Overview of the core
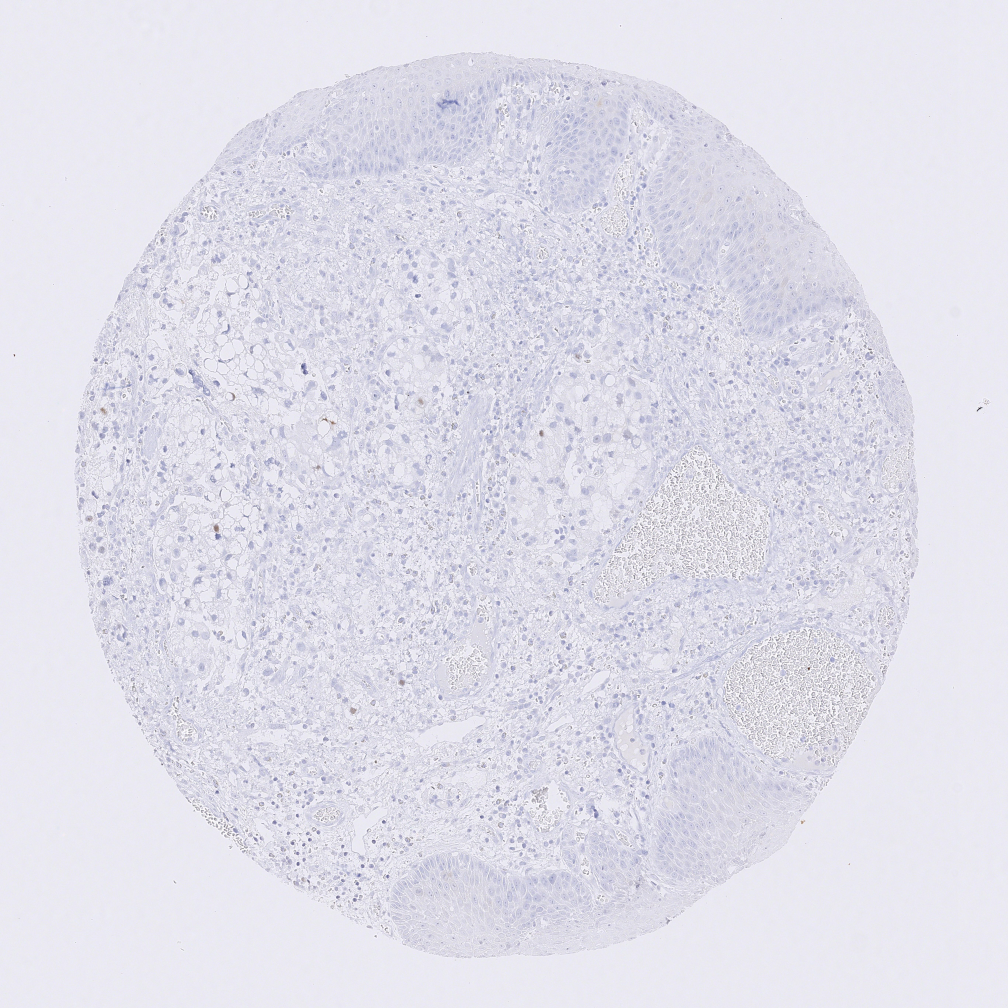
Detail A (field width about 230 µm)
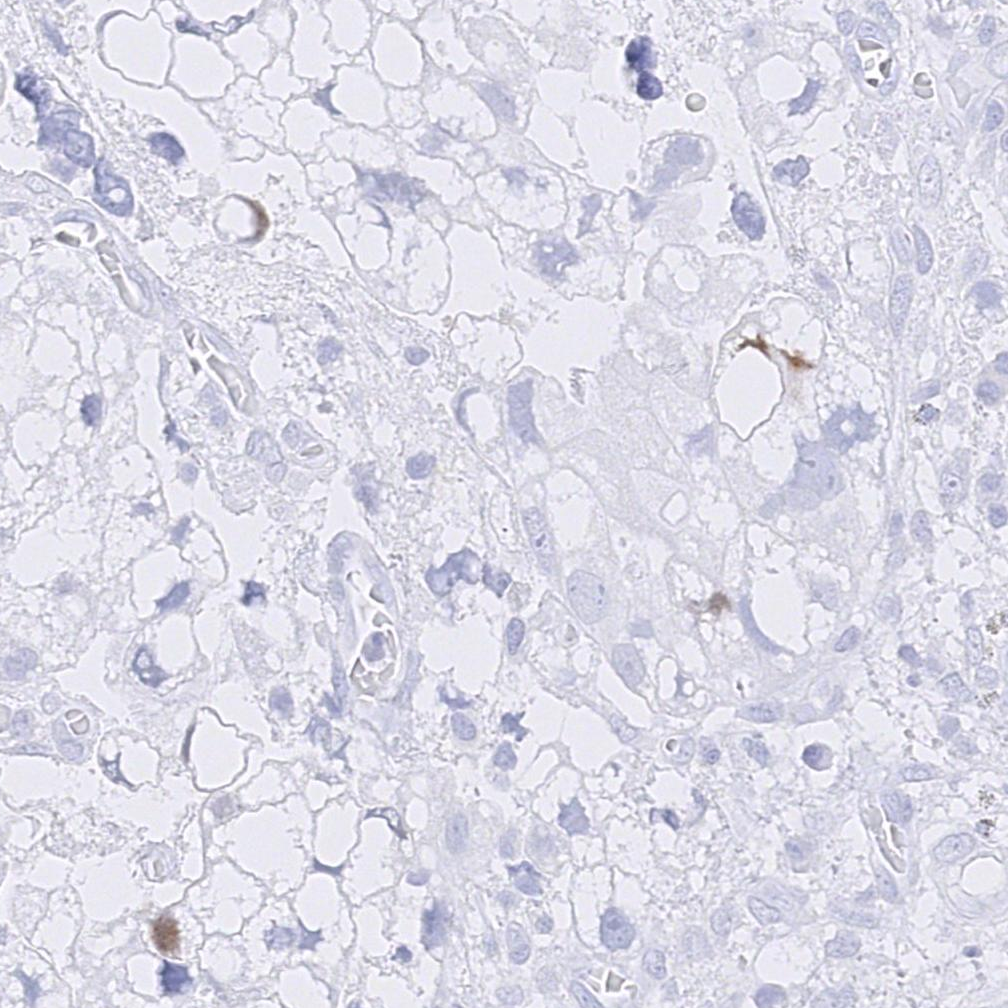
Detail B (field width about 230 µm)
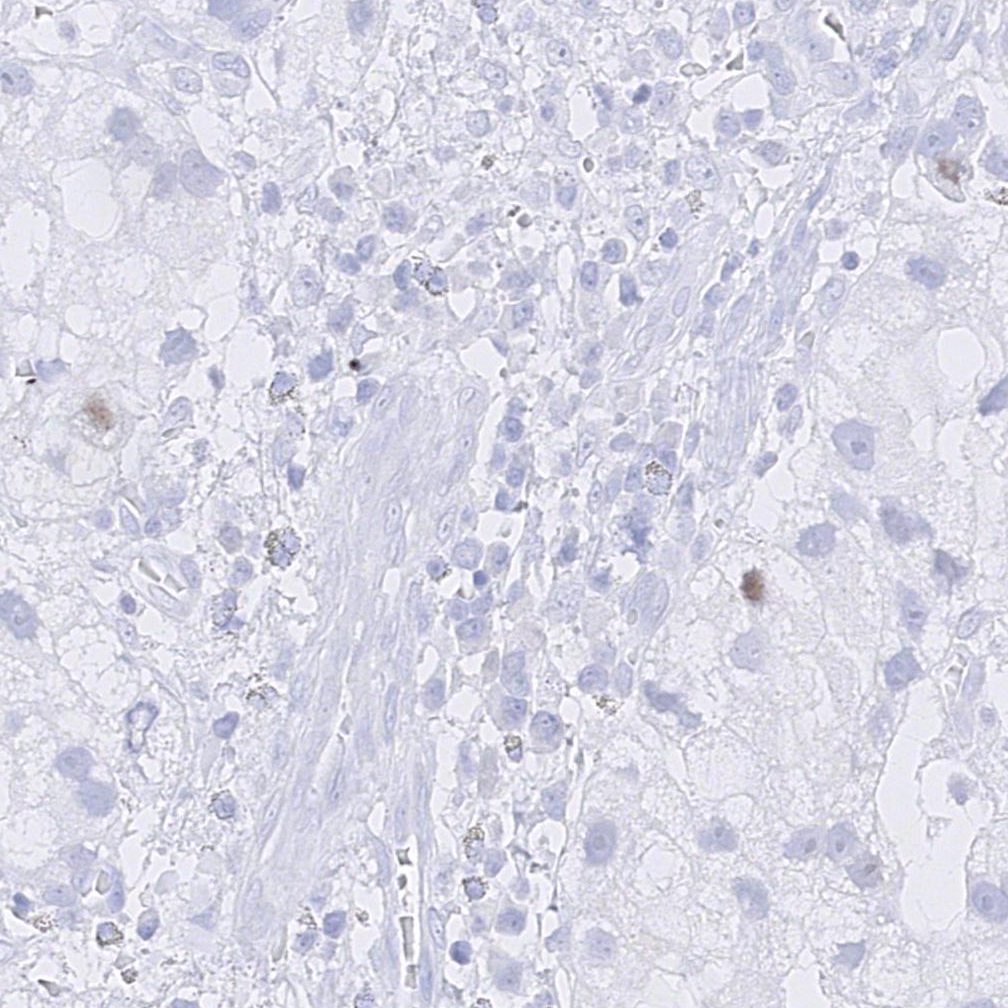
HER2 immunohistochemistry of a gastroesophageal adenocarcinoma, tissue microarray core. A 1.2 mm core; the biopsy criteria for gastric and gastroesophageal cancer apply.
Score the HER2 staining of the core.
HER2 IHC score 0, defined as no membrane staining, or staining in fewer than 5 tumor cells. The result is negative.